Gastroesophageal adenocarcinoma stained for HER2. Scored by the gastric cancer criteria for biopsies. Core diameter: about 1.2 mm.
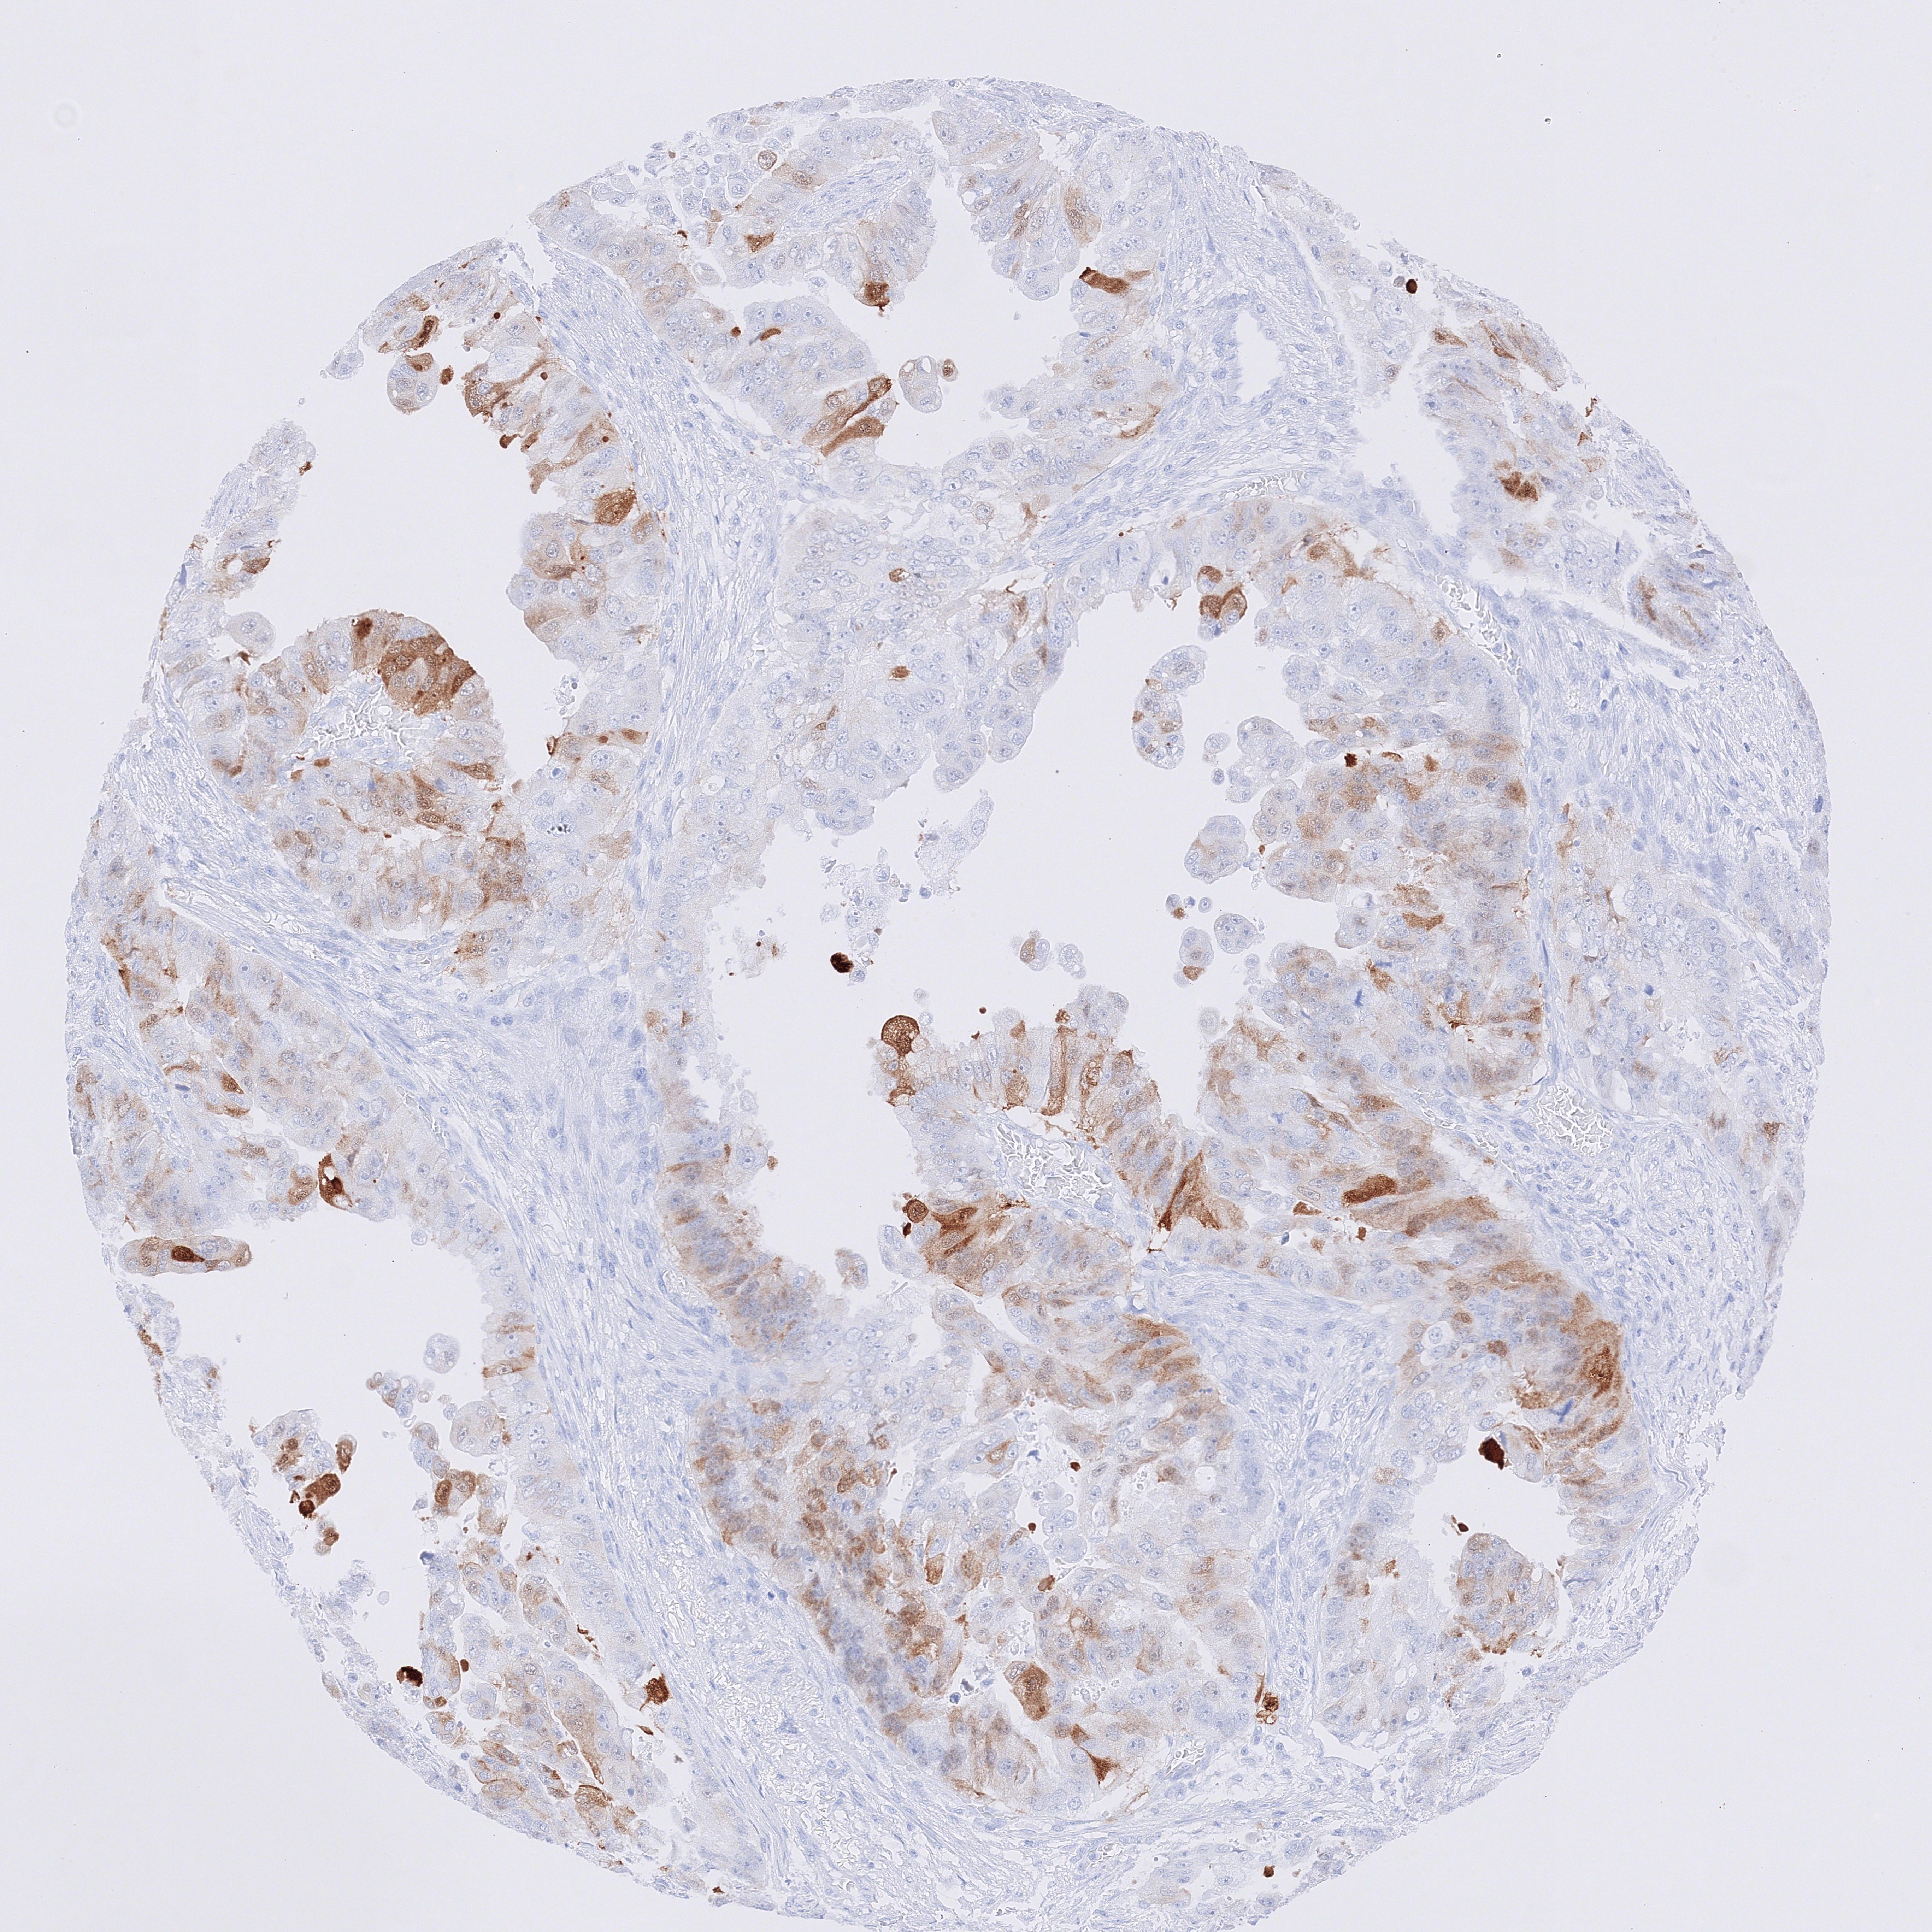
IHC score: 1+
Interpretation: negative